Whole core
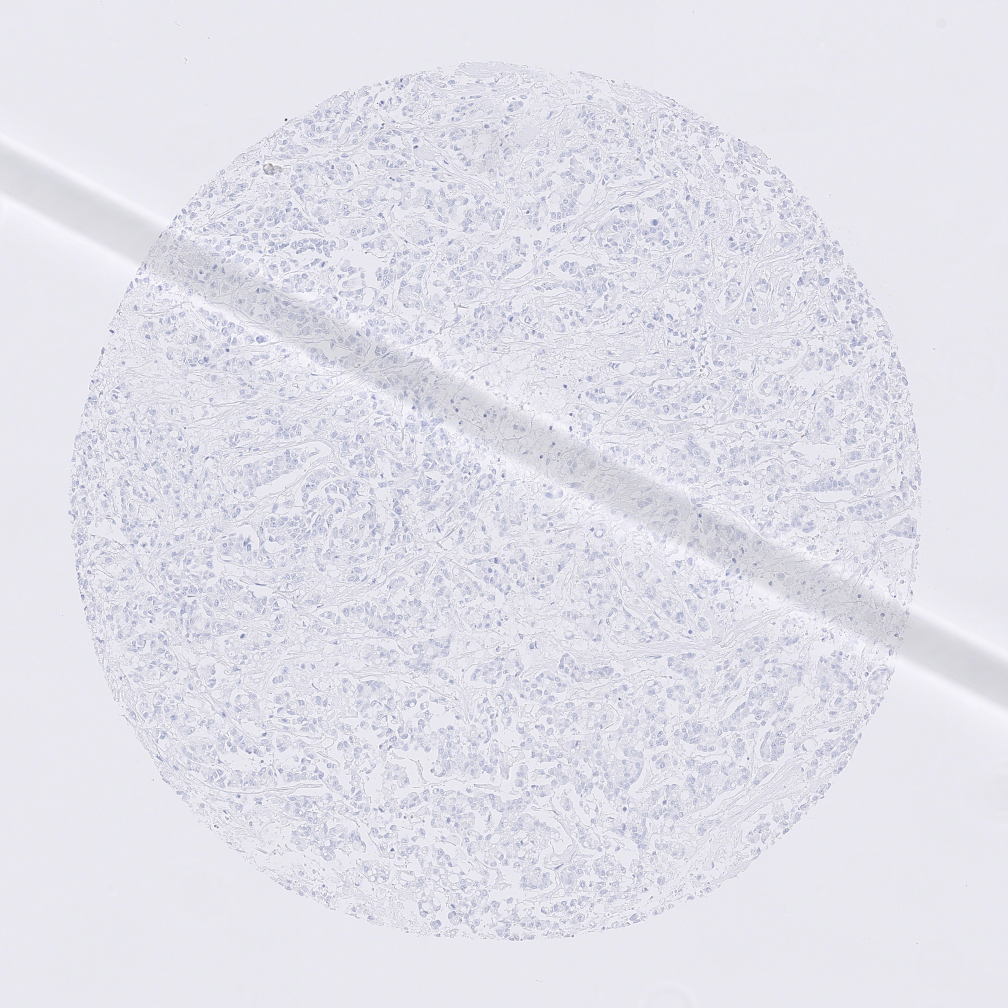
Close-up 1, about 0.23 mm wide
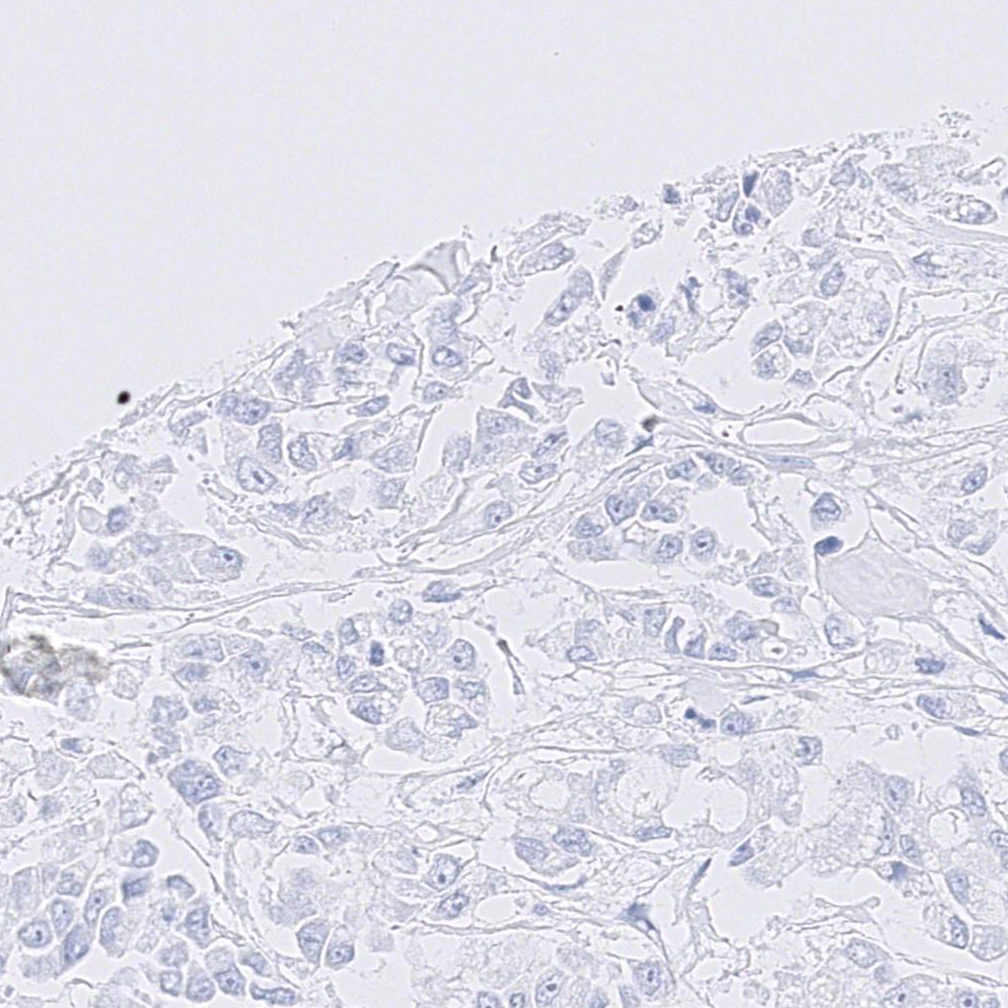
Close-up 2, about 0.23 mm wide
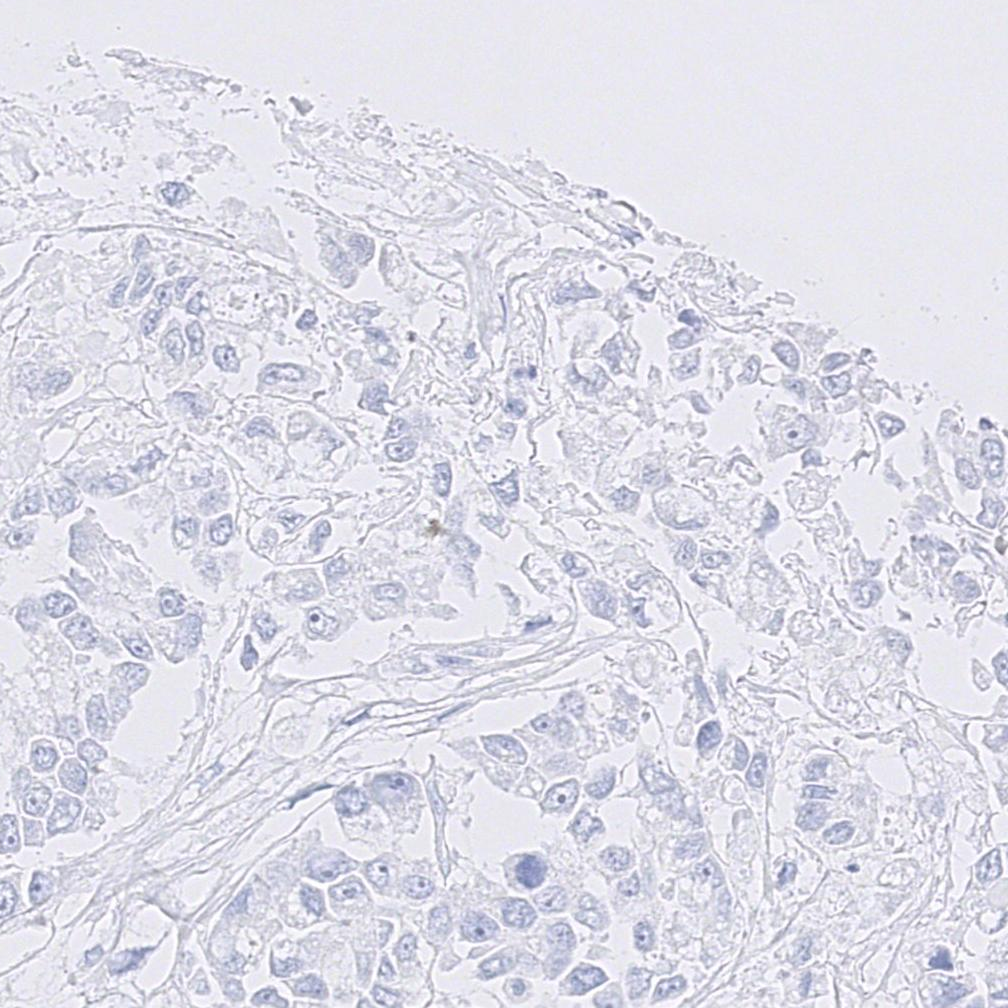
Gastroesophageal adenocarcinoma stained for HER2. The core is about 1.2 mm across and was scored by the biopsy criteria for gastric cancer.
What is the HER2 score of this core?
IHC score 0, defined as no group of 5 or more tumor cells with membrane staining. The result is negative.